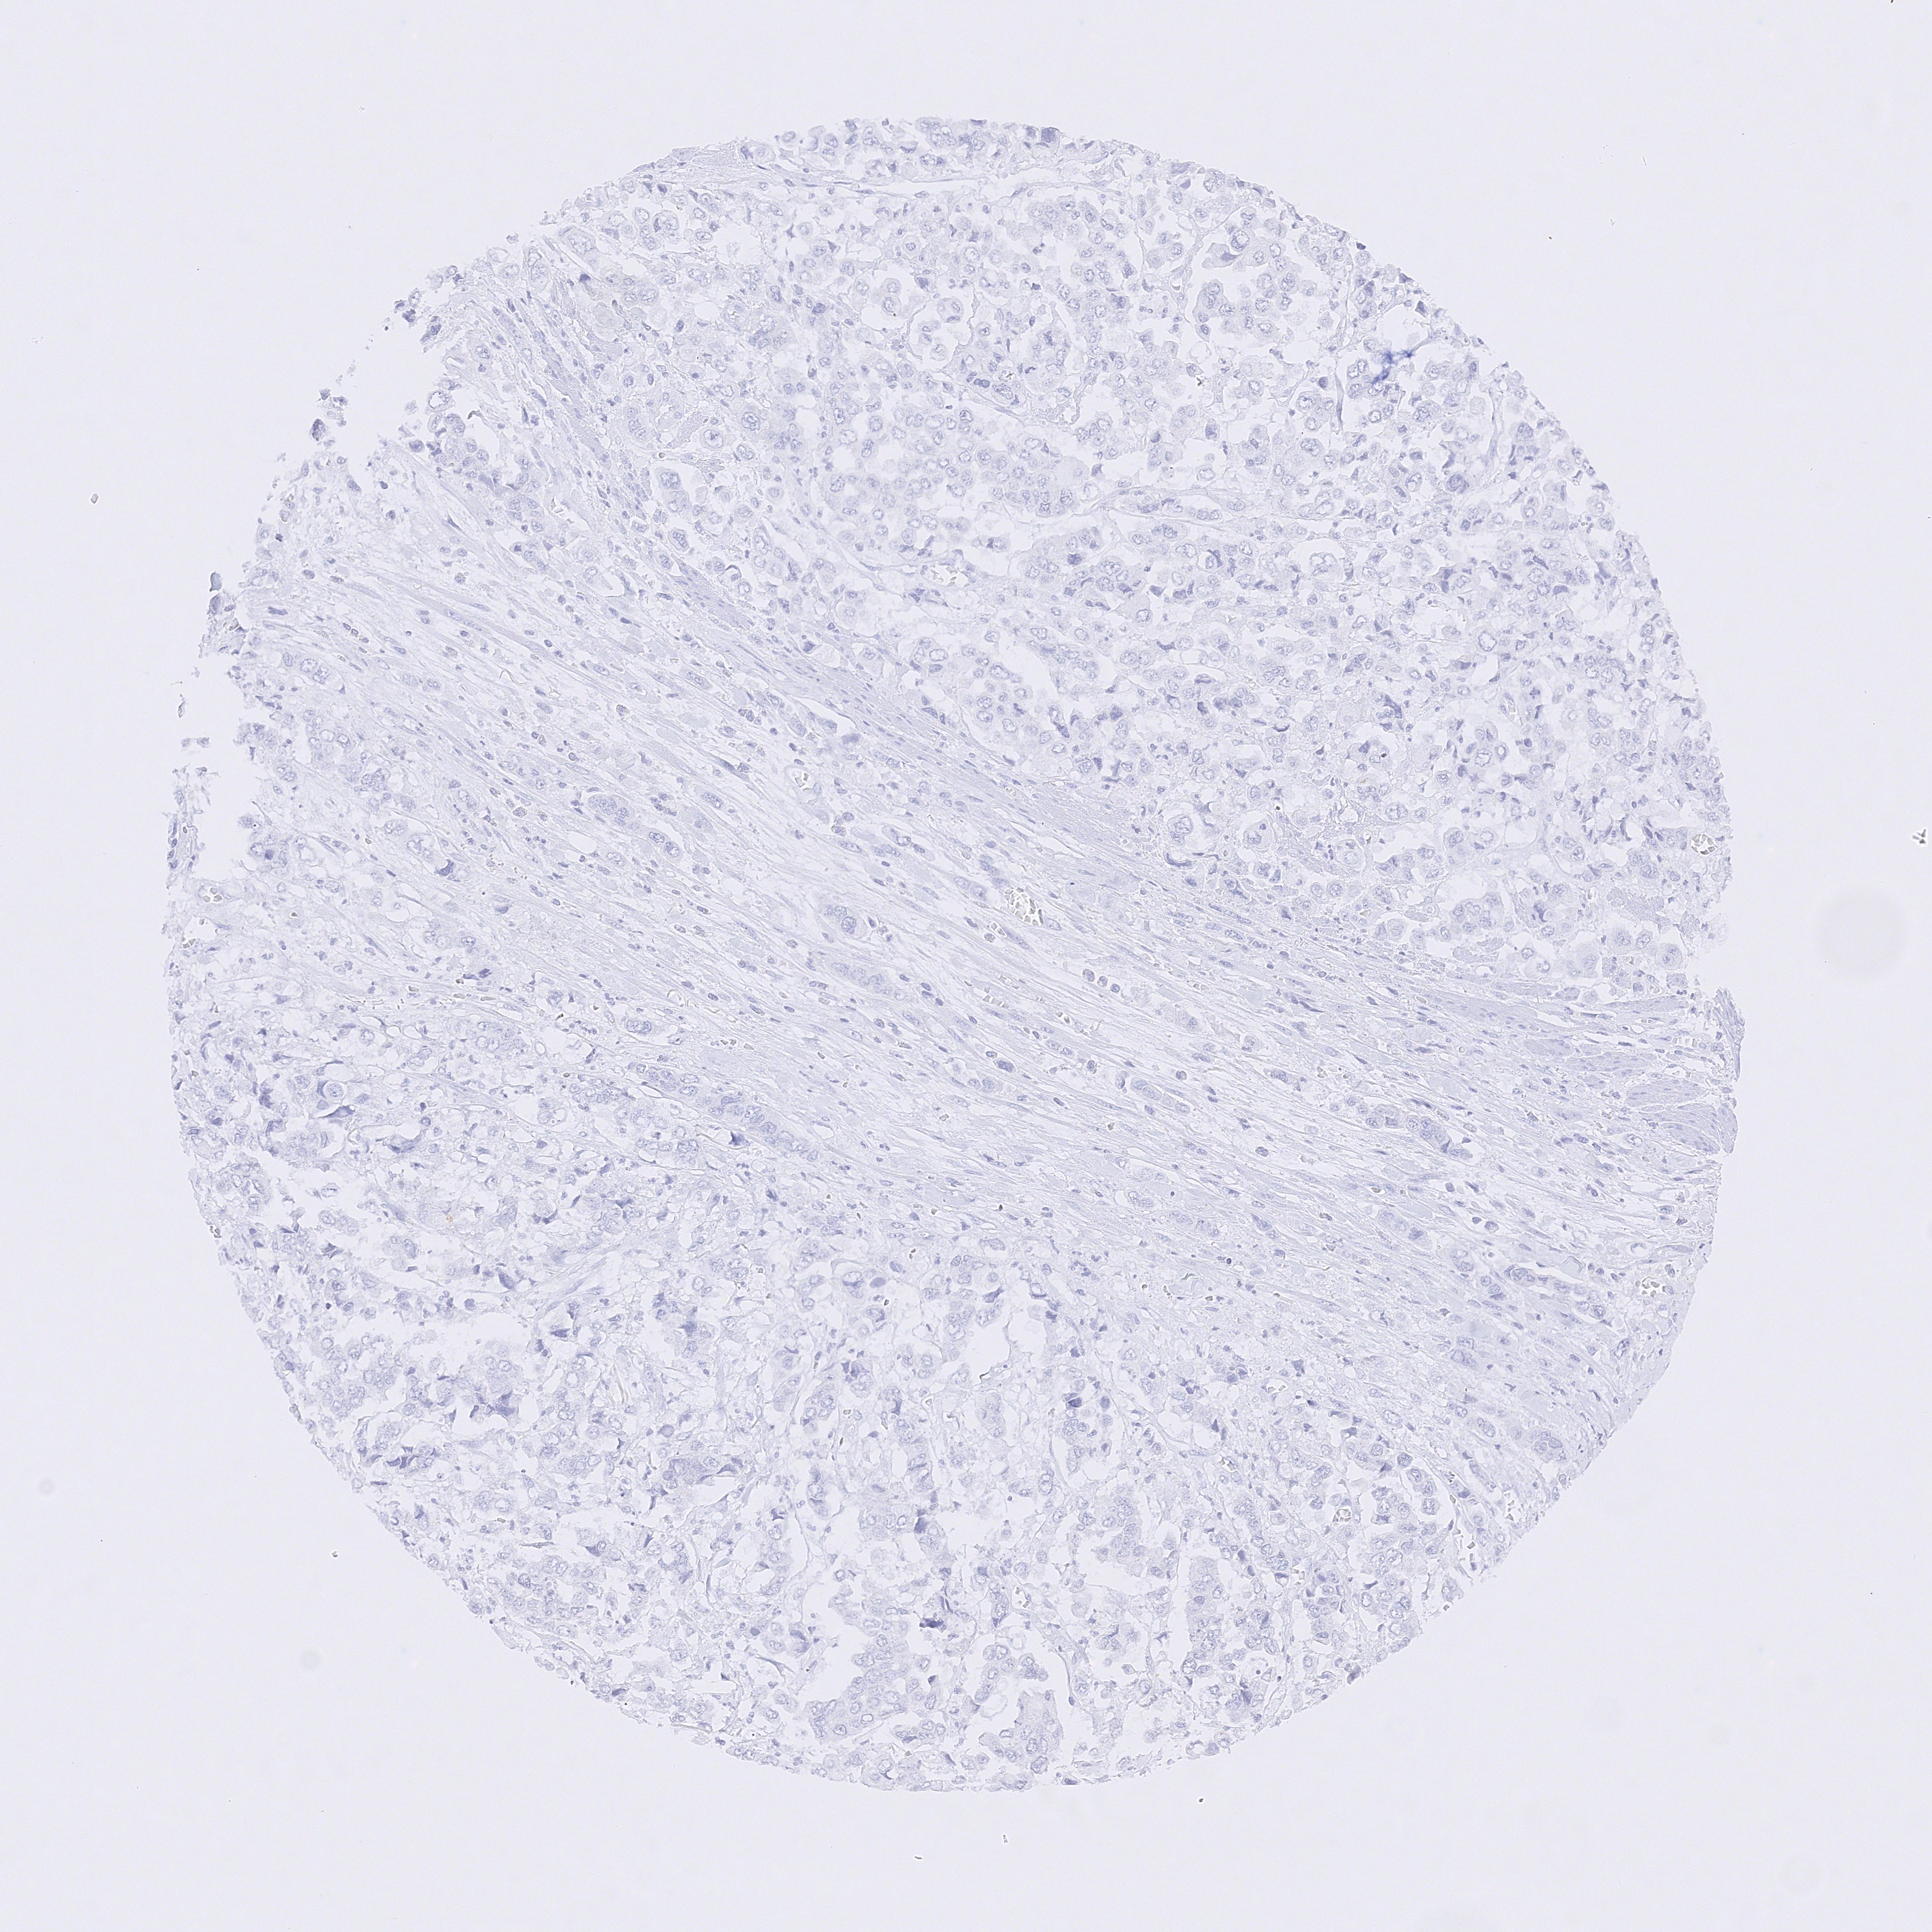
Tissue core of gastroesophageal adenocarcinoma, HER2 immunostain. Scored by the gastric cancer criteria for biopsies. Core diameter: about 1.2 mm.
Negative for HER2 by immunohistochemistry (score 0).